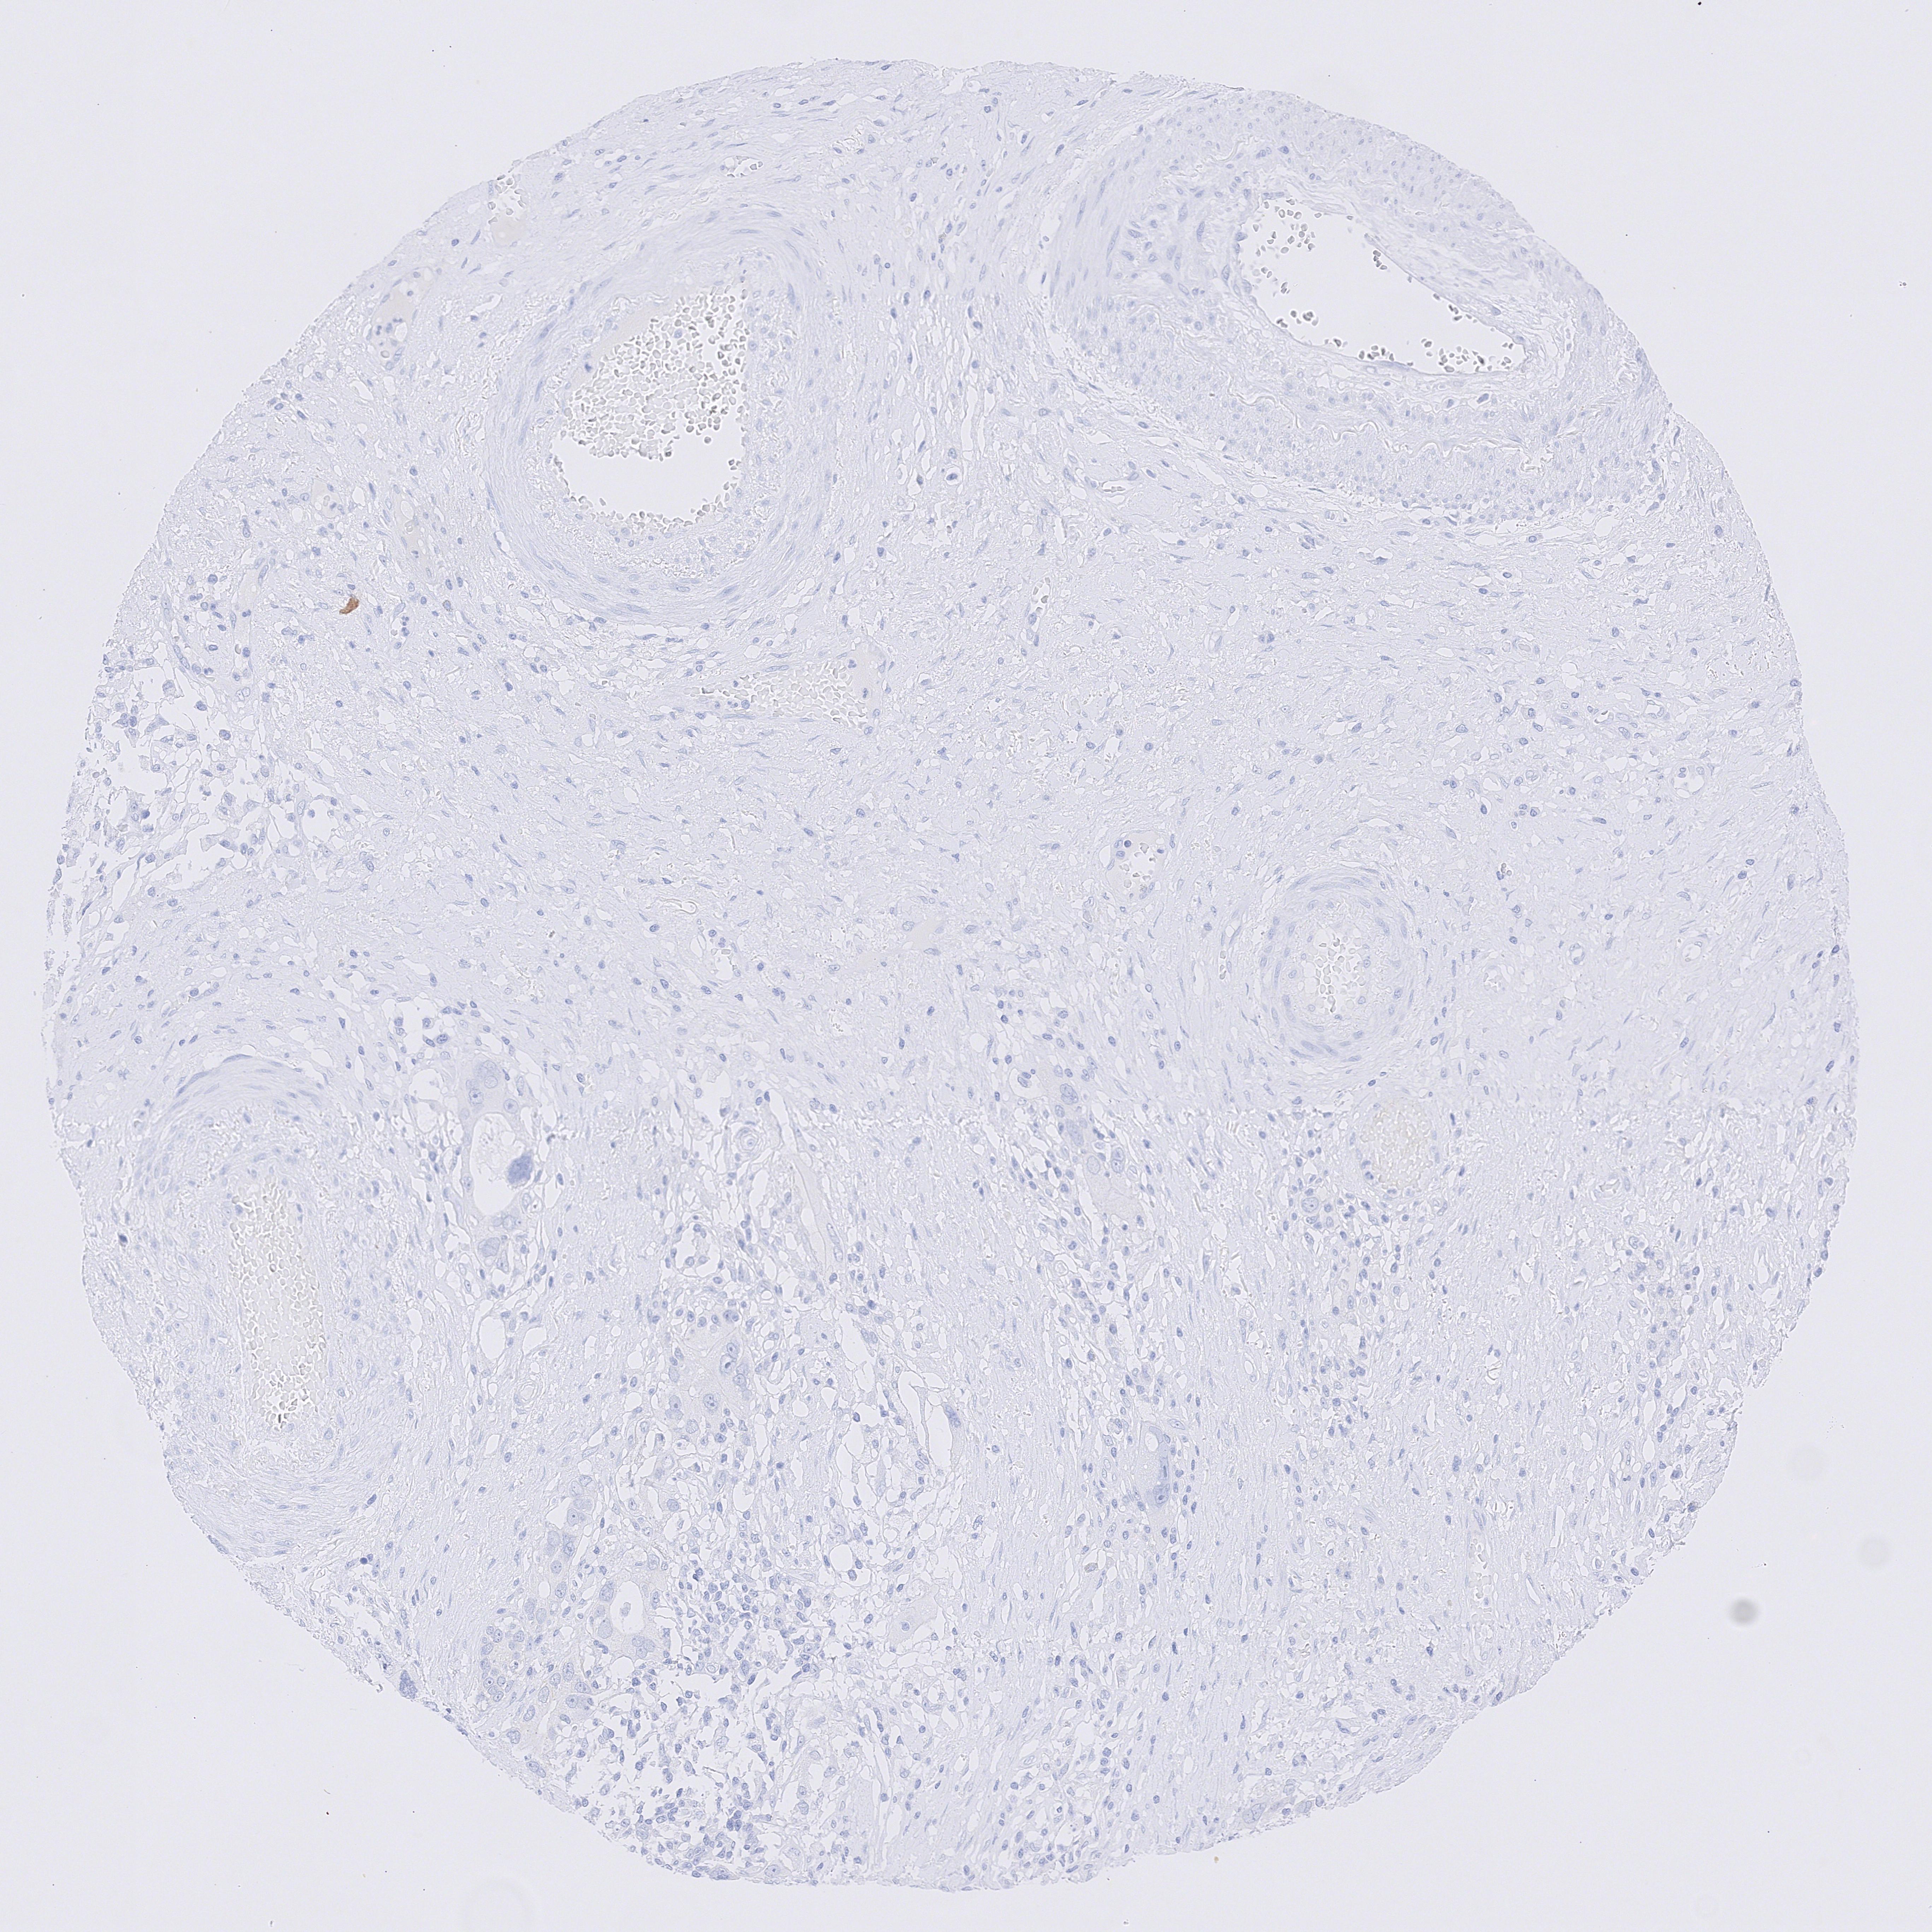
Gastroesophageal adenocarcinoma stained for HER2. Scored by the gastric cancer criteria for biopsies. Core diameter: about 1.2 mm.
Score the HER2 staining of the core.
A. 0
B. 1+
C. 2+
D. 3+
A. 0